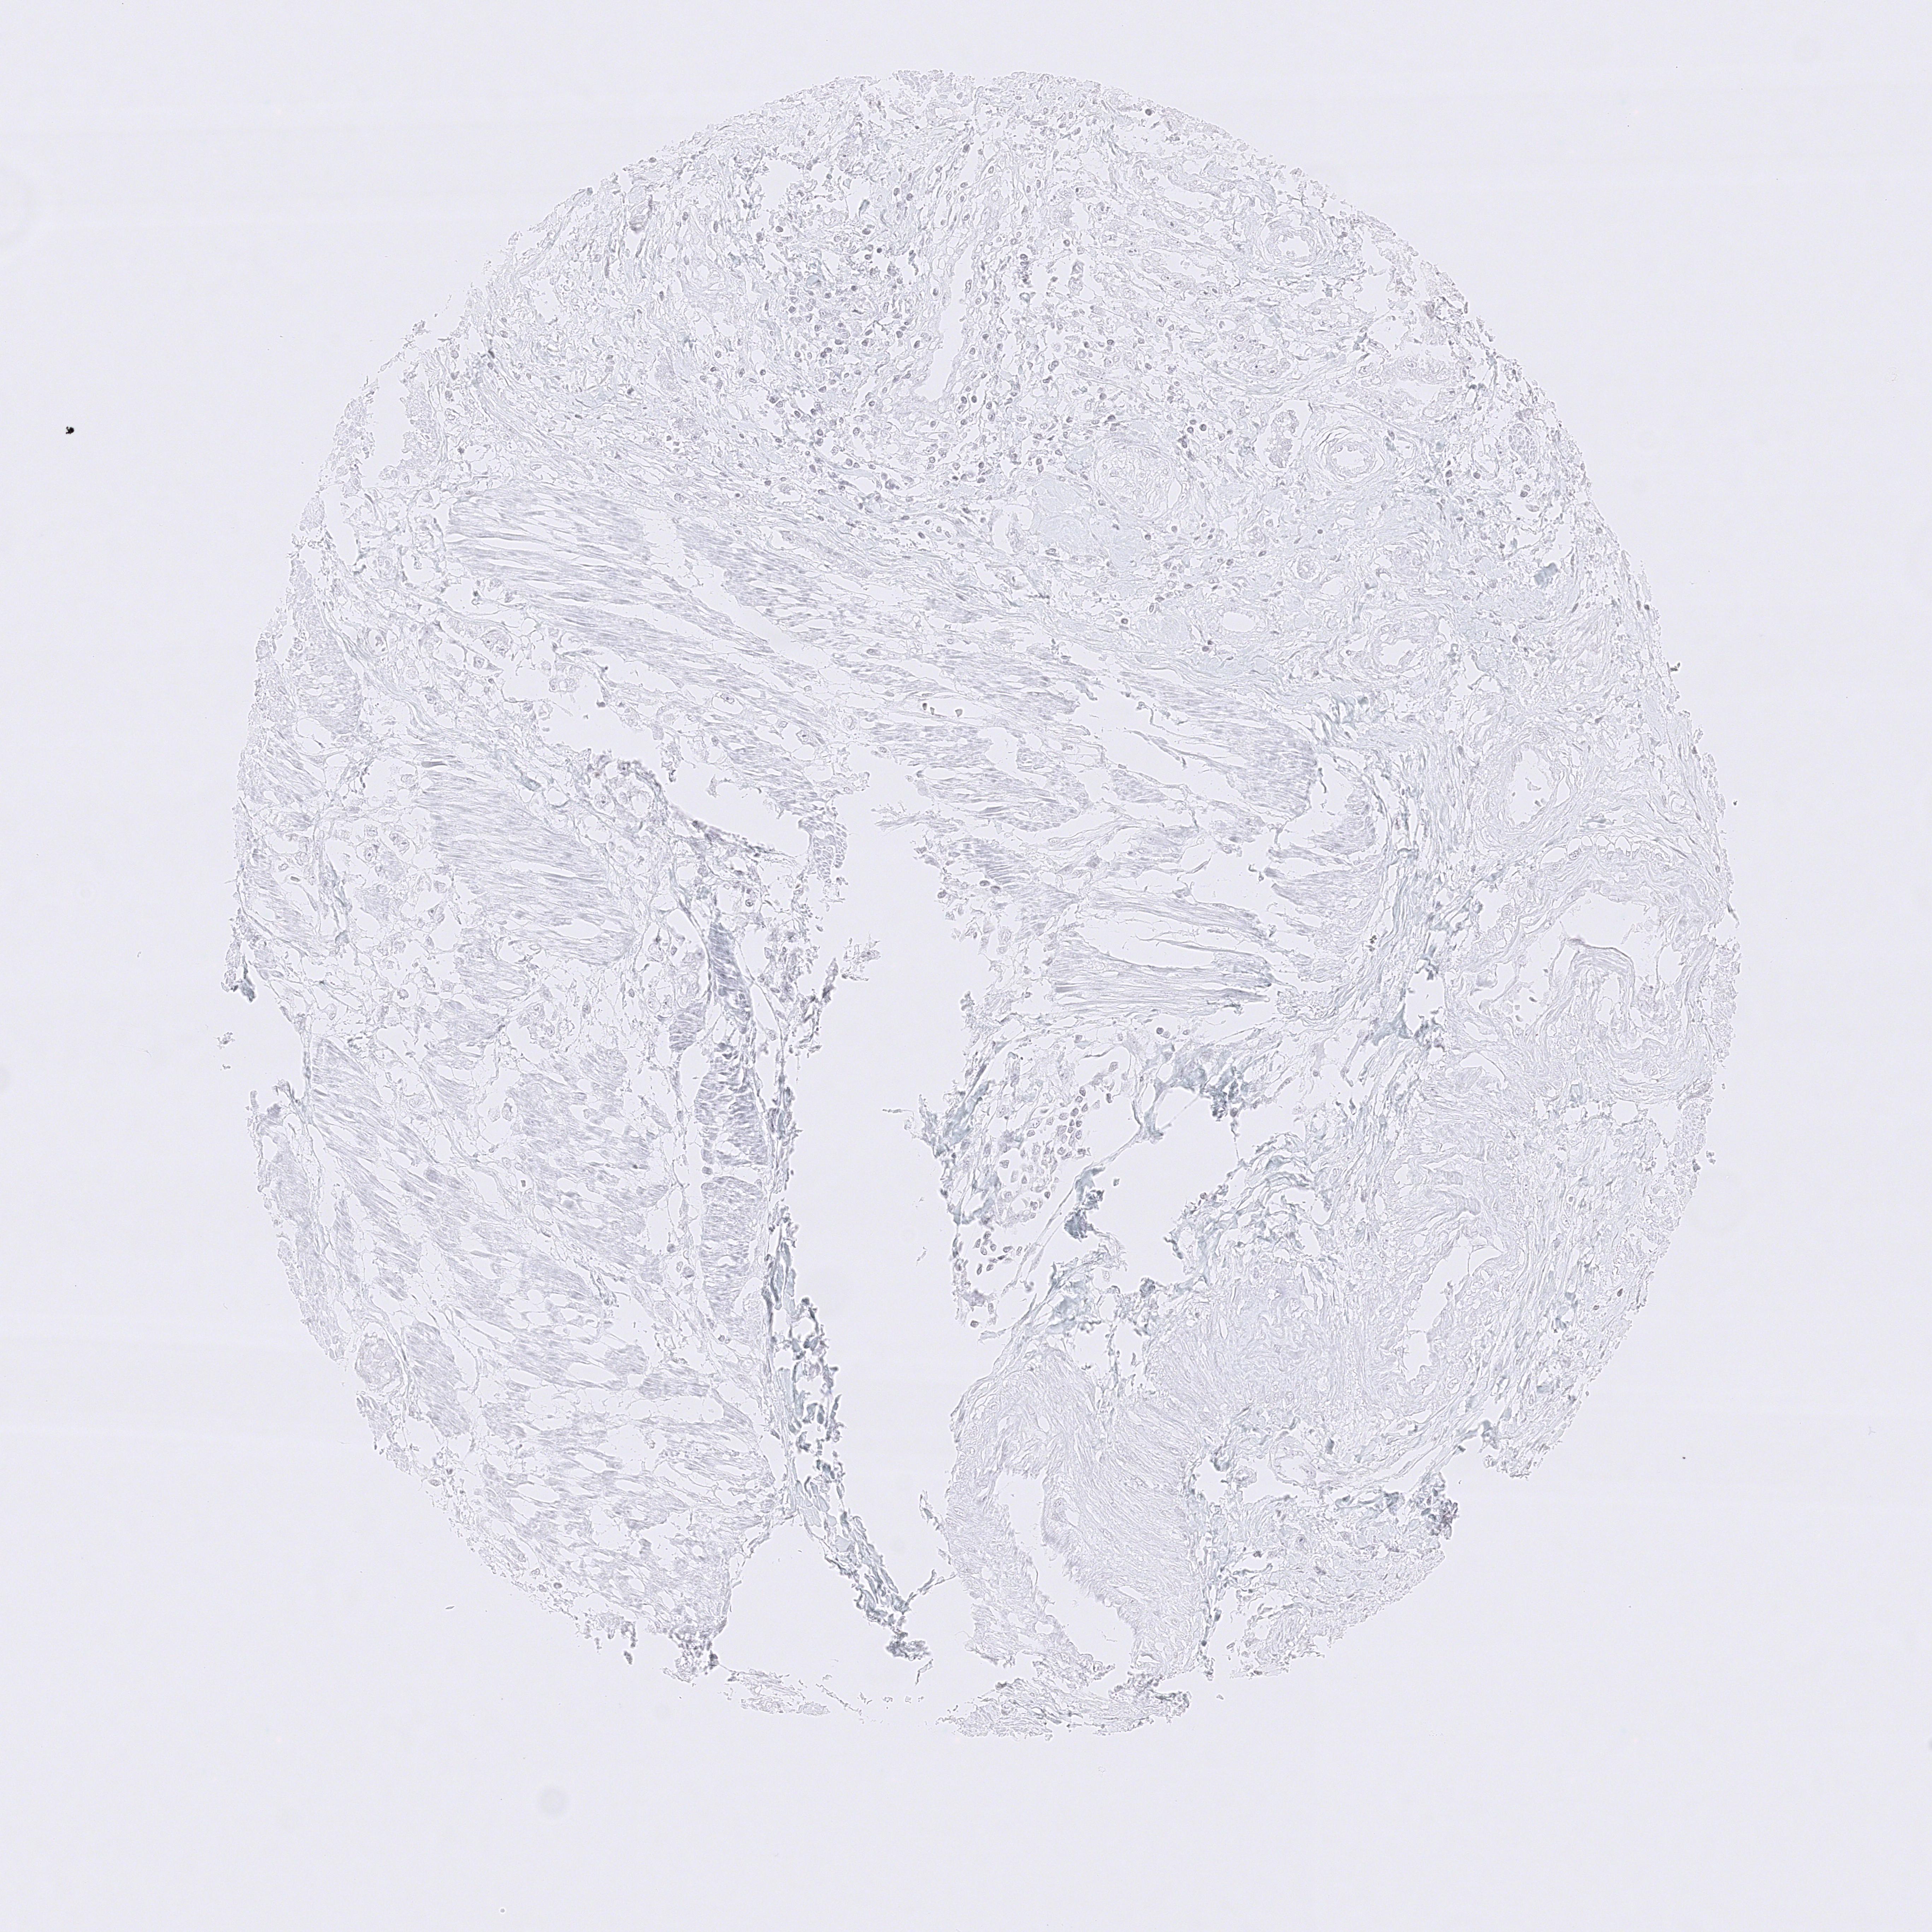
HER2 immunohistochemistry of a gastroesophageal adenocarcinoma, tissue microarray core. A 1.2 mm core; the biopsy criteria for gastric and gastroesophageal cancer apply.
IHC score 0, negative.